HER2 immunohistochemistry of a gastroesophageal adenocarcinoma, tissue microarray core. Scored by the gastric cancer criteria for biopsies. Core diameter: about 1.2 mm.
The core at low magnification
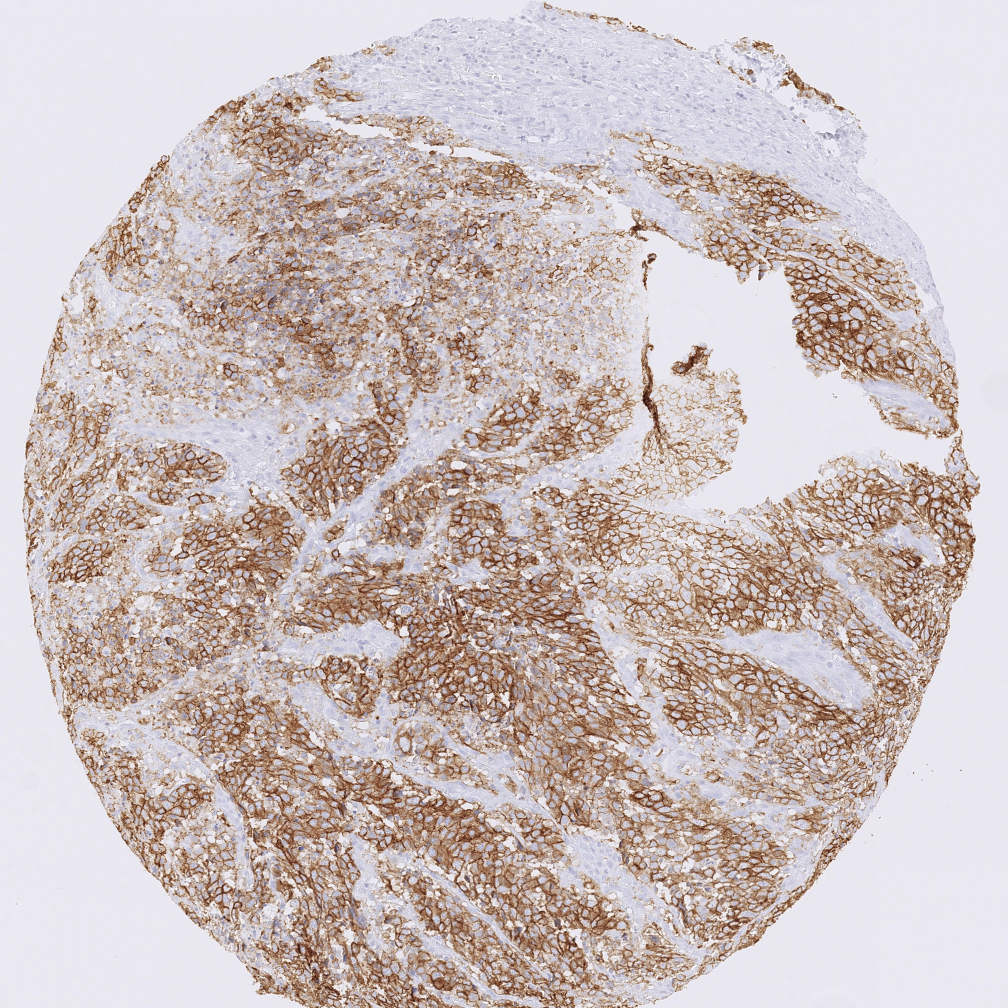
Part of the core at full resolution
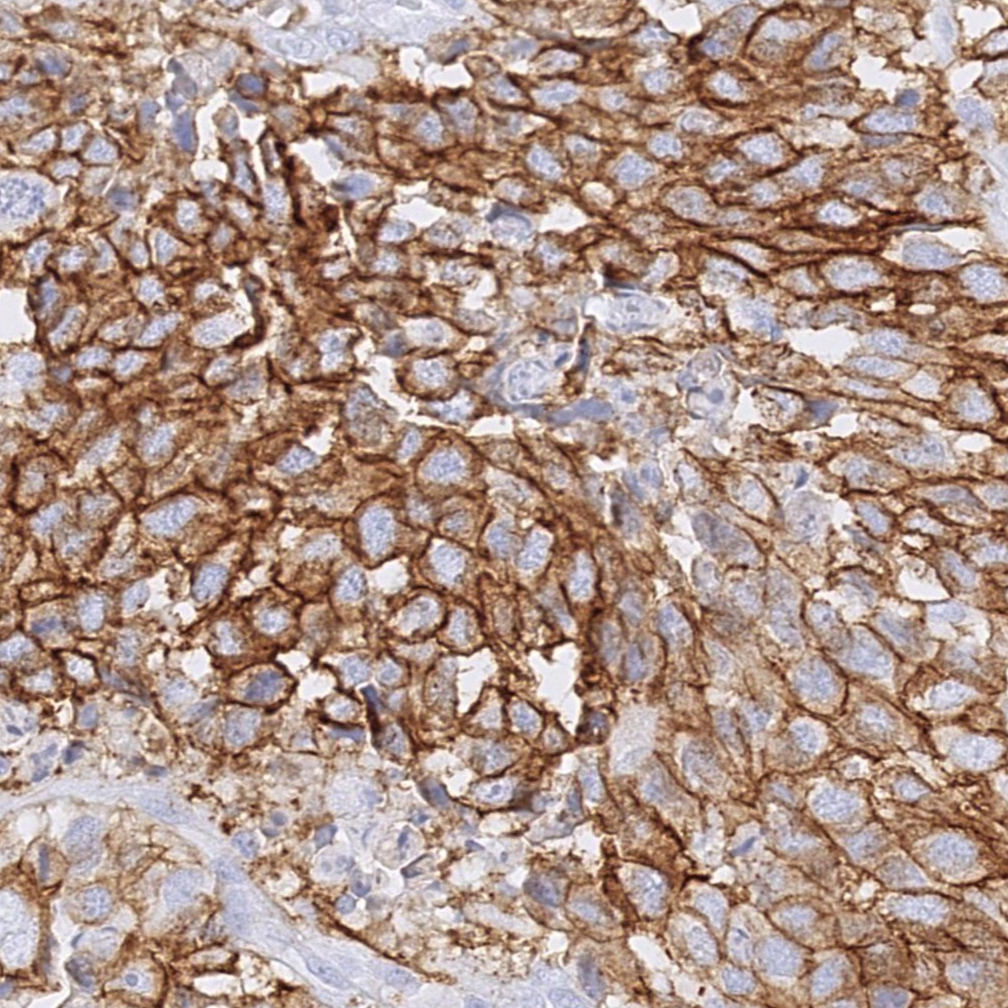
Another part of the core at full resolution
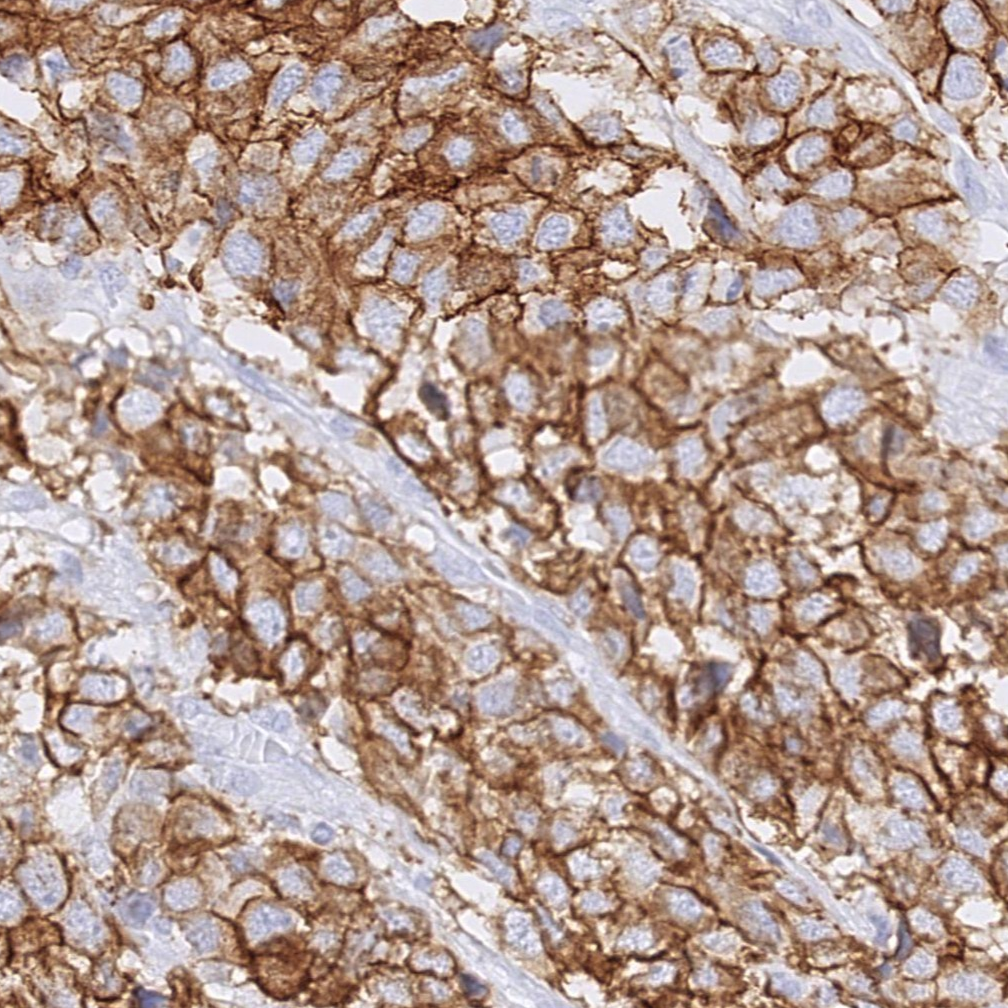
Score 3+, which is positive.